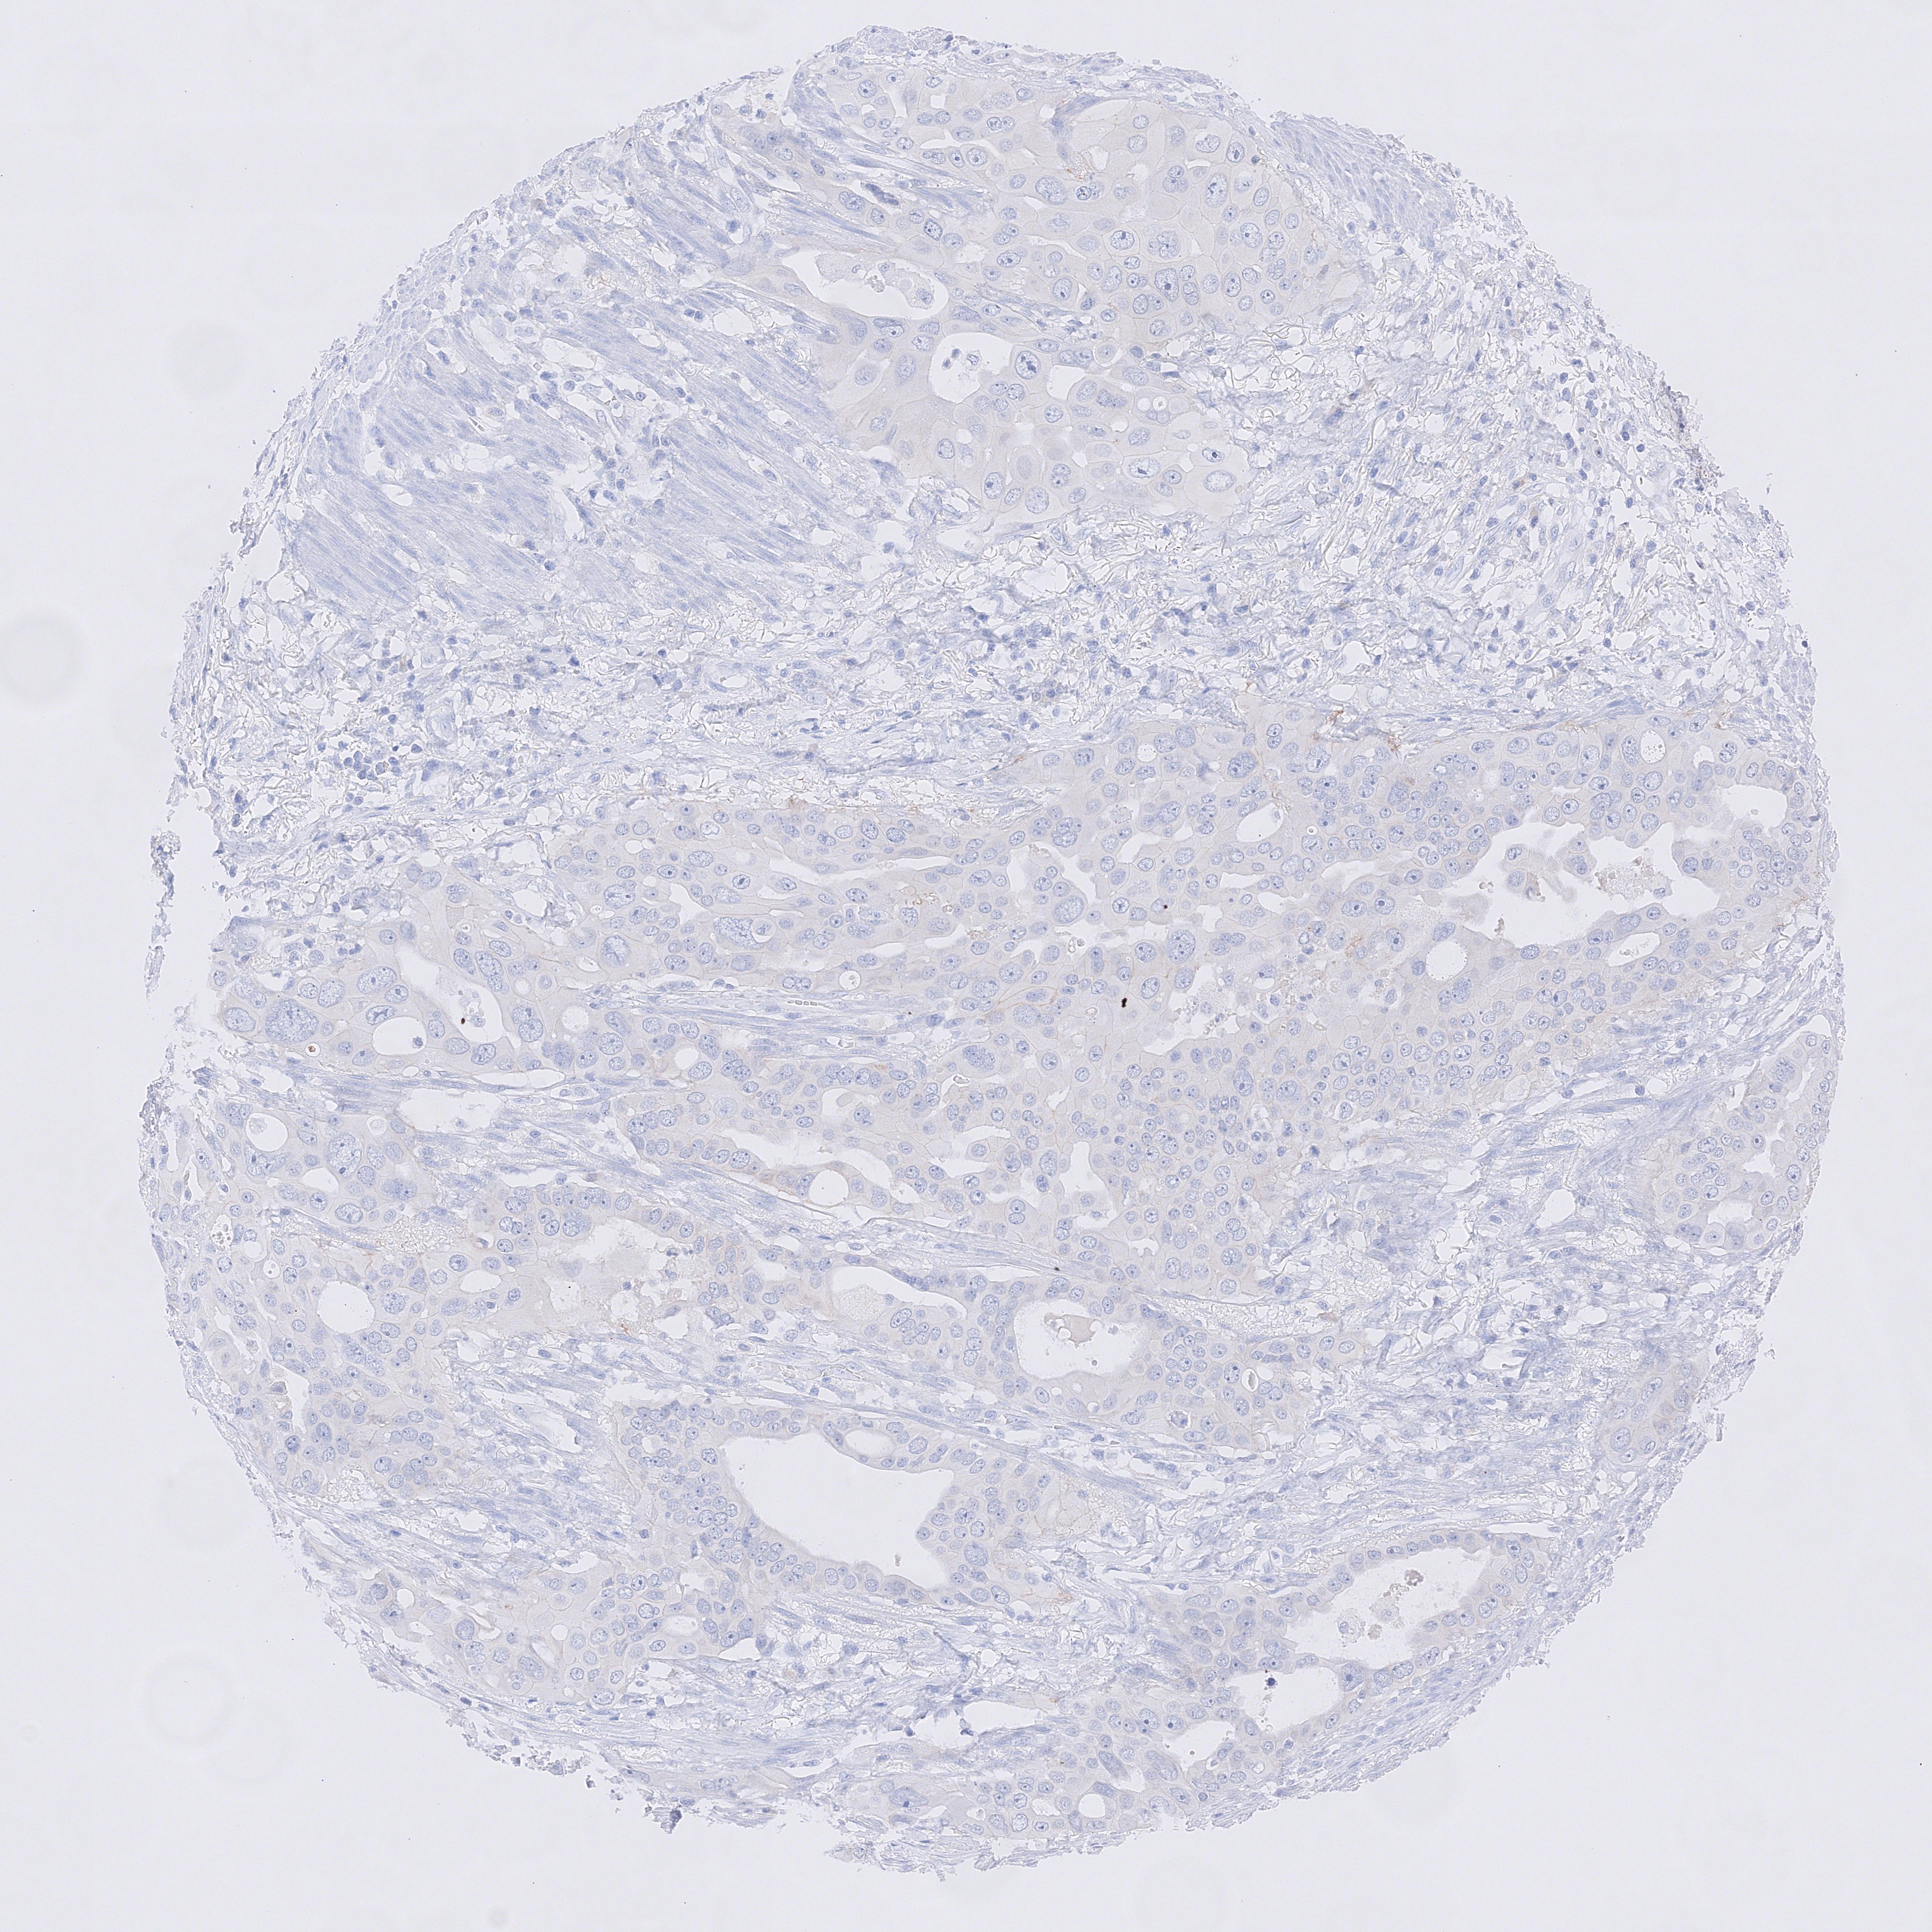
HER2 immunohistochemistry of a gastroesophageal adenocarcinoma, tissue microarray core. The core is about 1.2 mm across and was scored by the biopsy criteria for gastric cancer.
HER2 status: negative